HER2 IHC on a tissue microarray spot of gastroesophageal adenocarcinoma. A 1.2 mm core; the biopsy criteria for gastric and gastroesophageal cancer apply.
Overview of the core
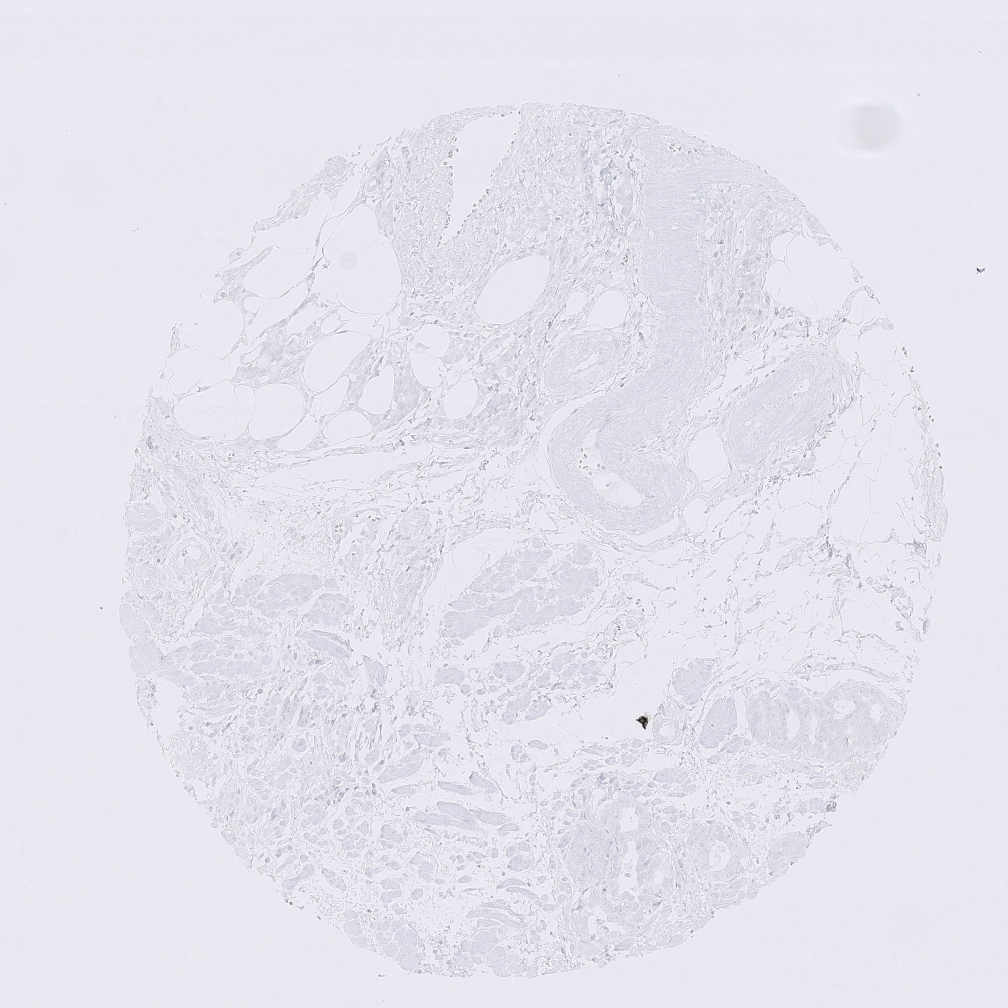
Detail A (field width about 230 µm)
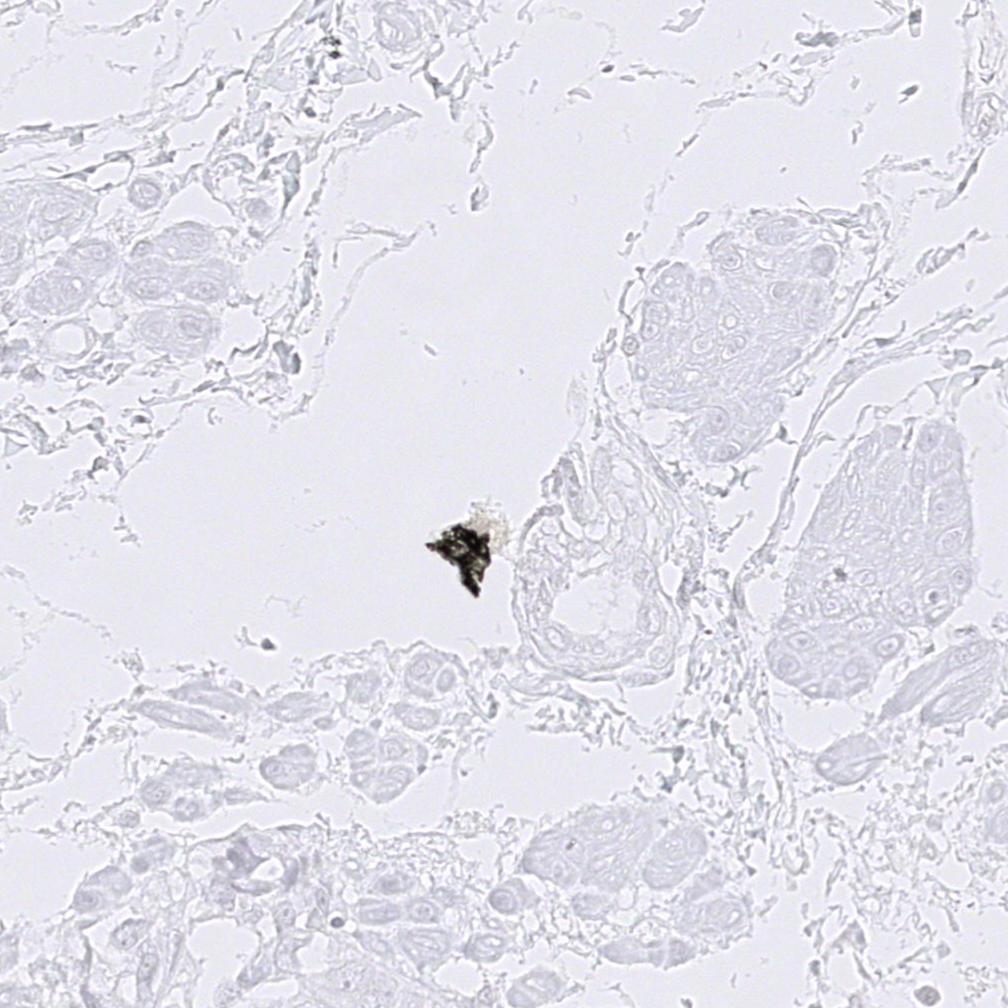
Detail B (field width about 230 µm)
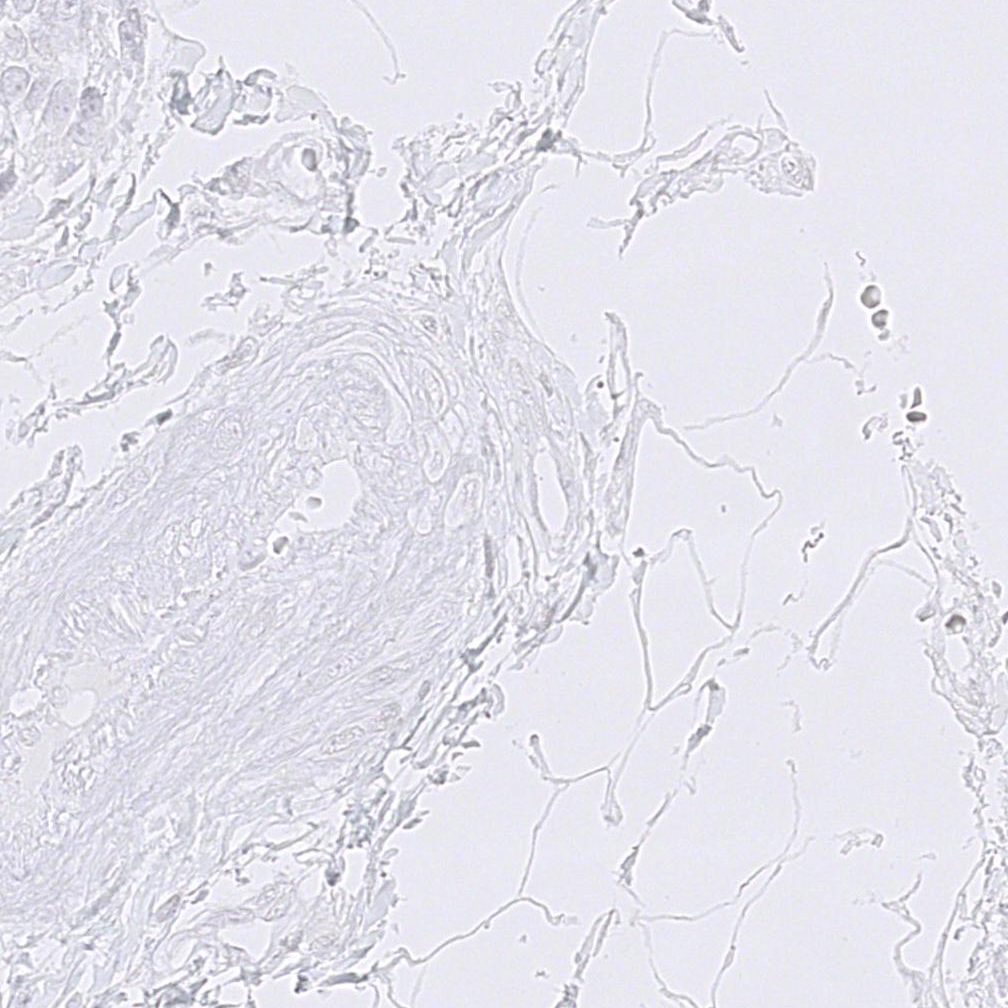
Score 0, which is negative.